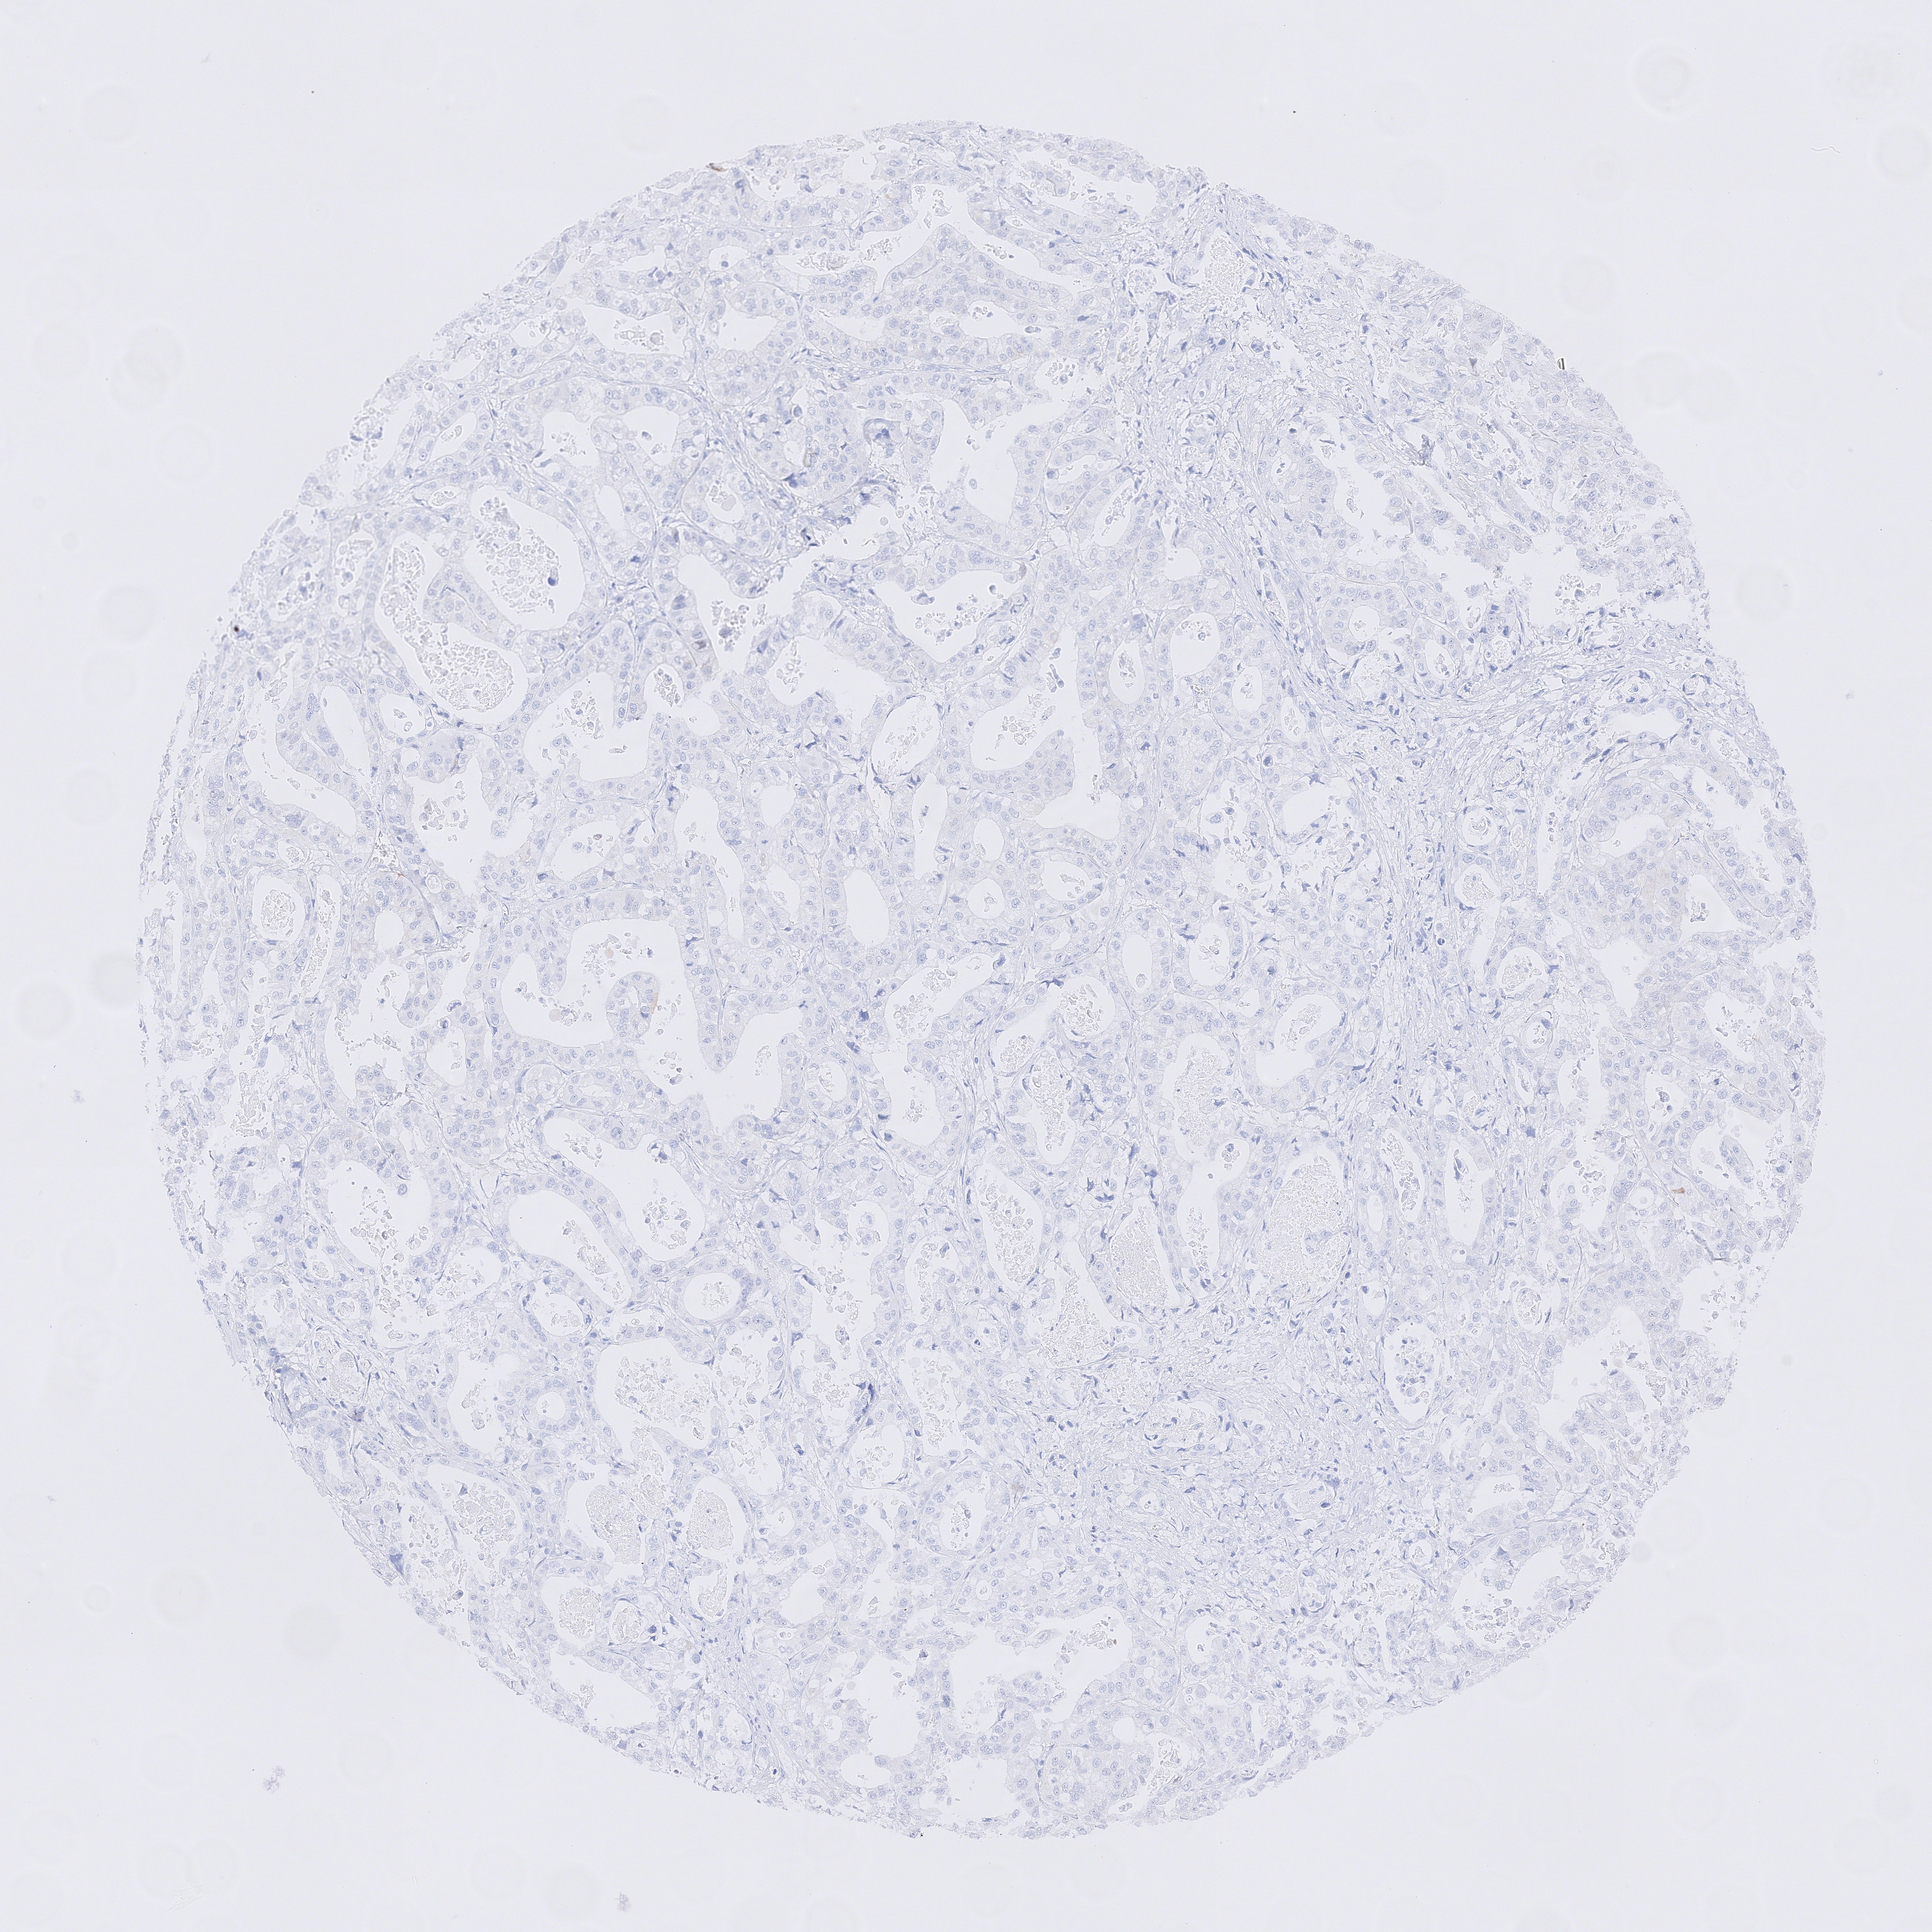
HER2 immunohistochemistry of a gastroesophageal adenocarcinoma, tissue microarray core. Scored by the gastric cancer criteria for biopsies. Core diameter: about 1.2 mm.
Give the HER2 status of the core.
This core's HER2 status is negative.